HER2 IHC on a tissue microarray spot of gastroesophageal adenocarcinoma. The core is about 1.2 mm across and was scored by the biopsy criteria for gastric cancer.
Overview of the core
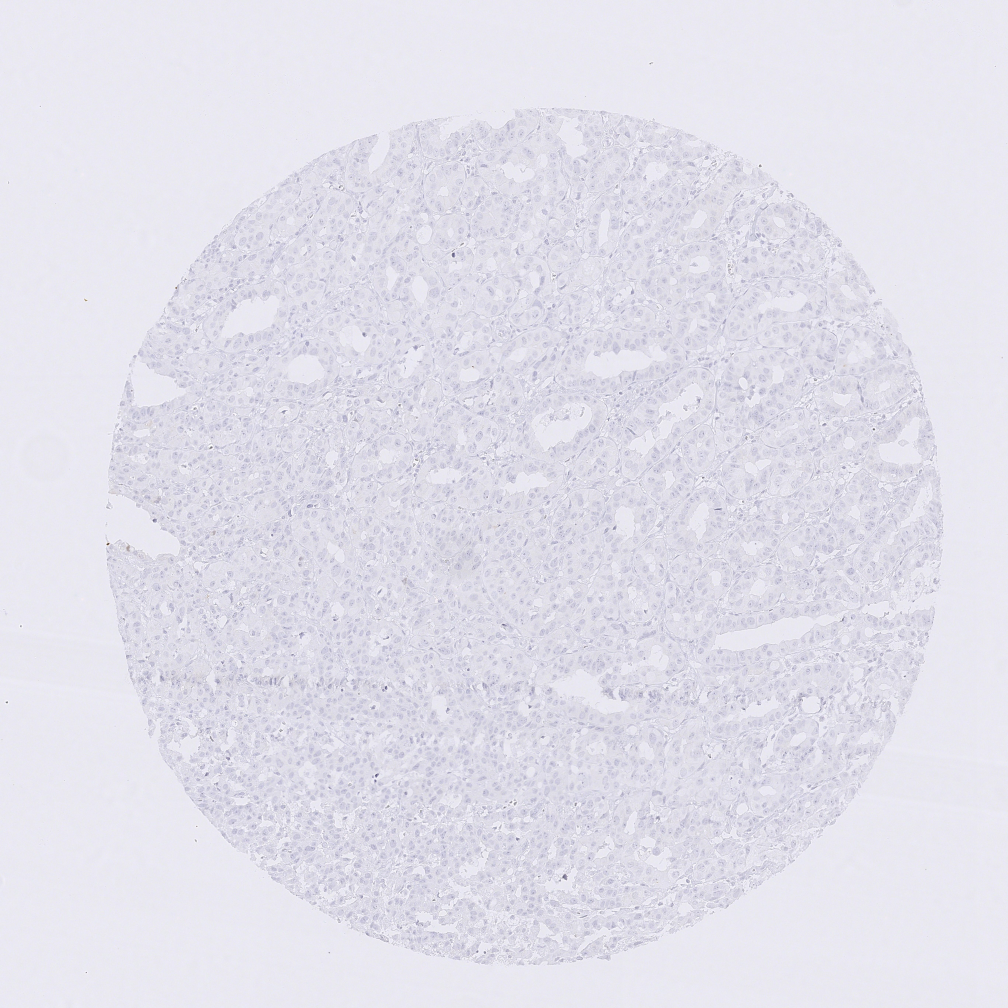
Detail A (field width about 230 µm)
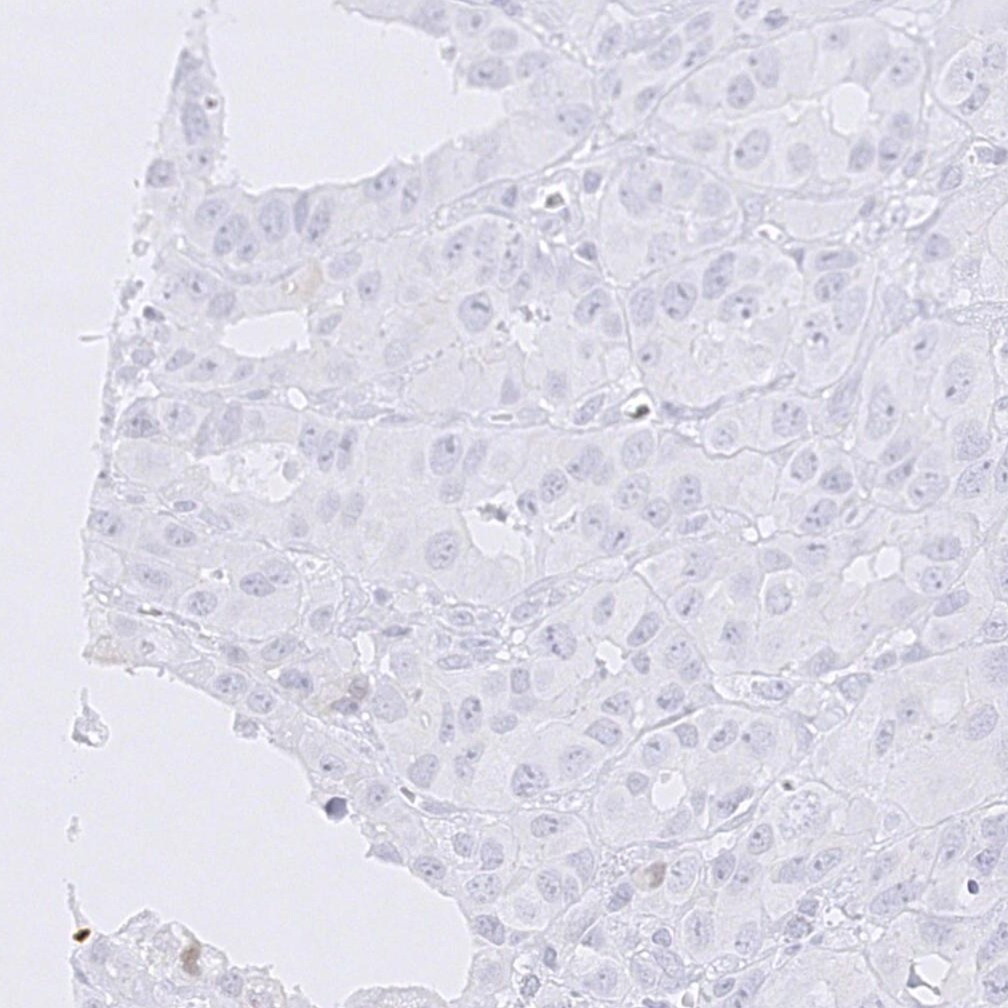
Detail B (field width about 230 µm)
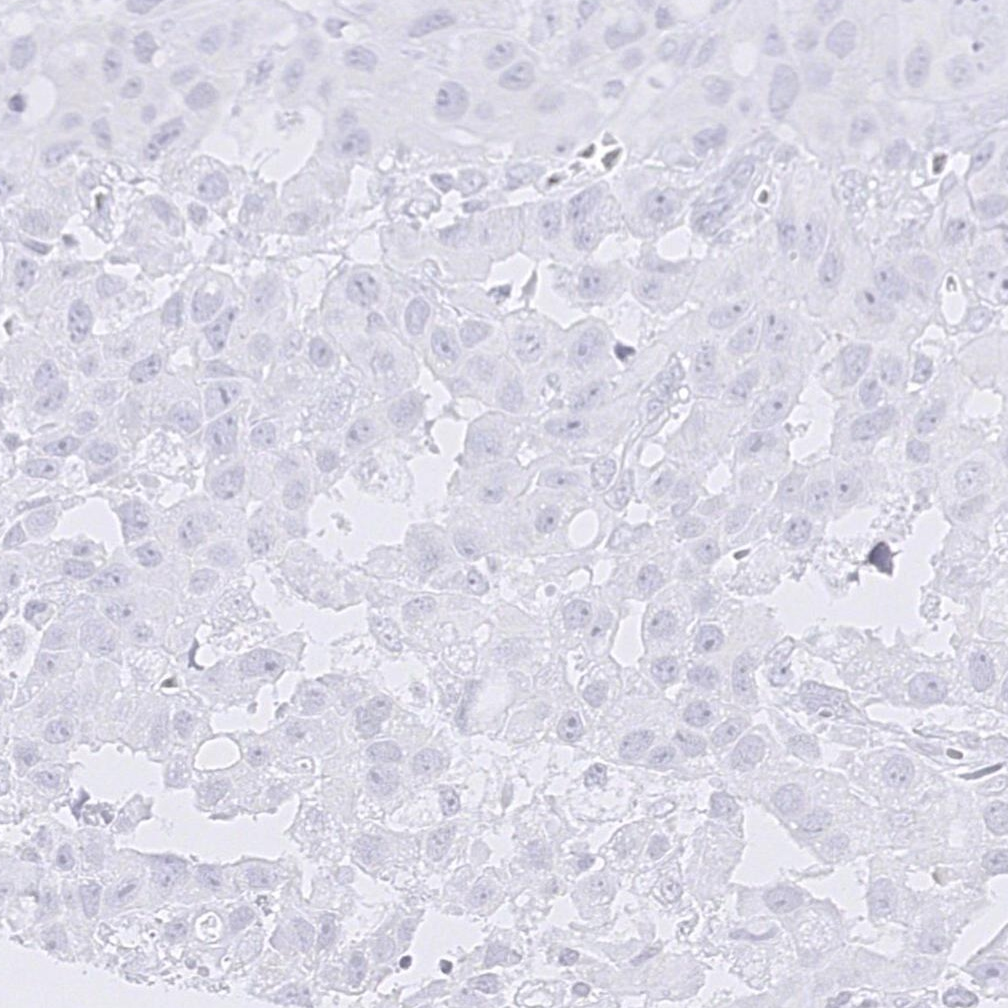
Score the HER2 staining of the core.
HER2 score: 0, negative. This score means no group of 5 or more tumor cells with membrane staining.